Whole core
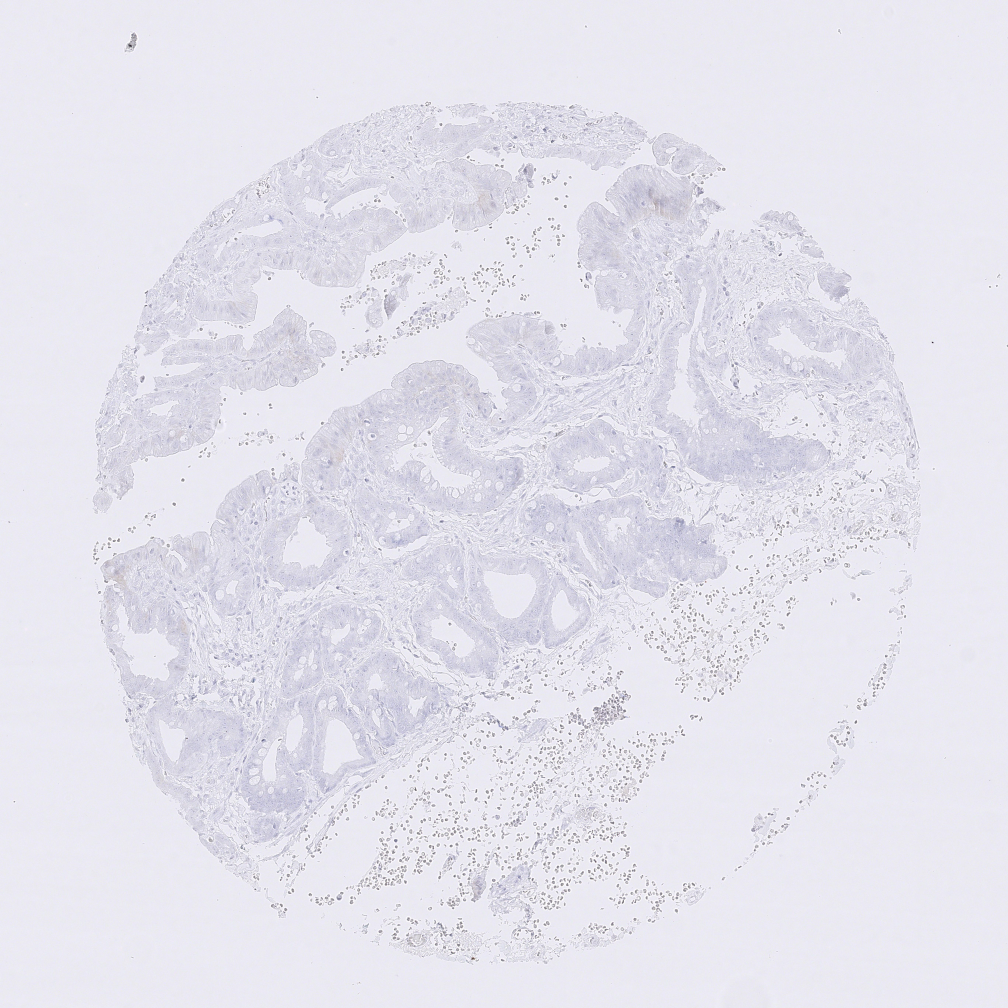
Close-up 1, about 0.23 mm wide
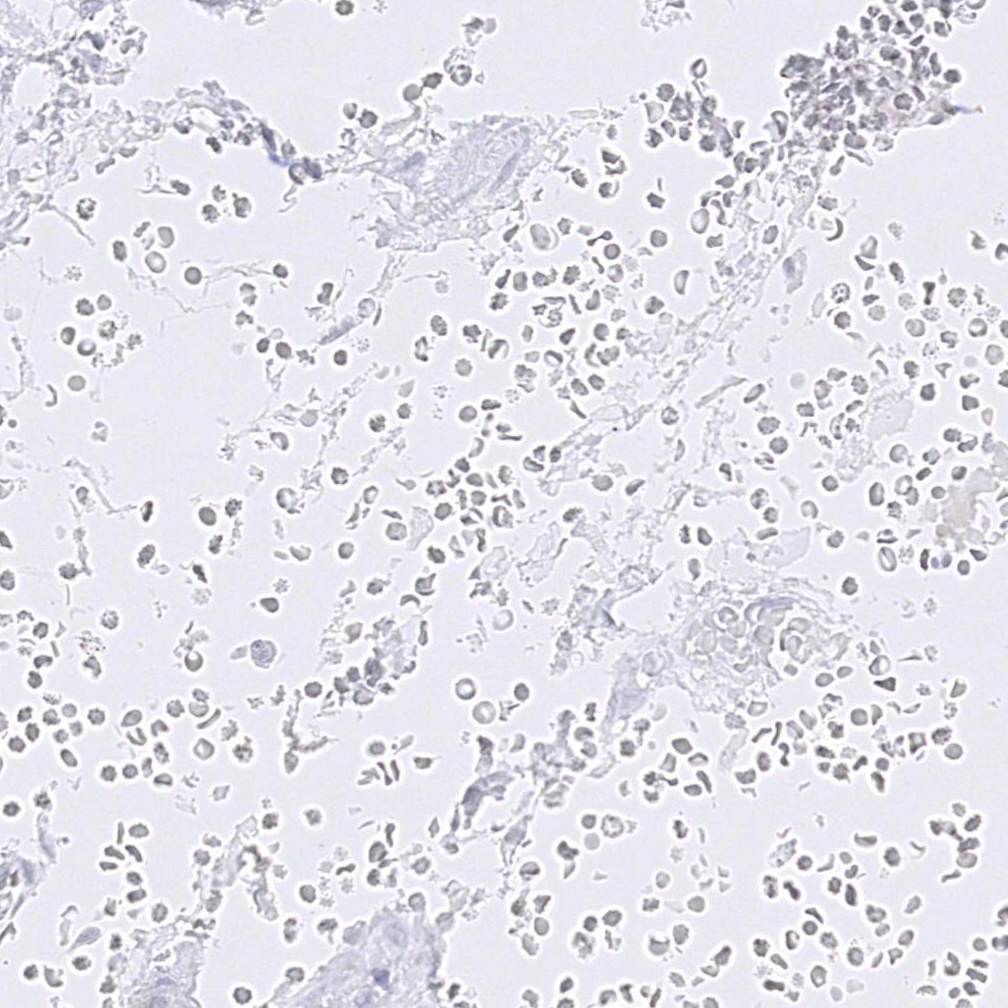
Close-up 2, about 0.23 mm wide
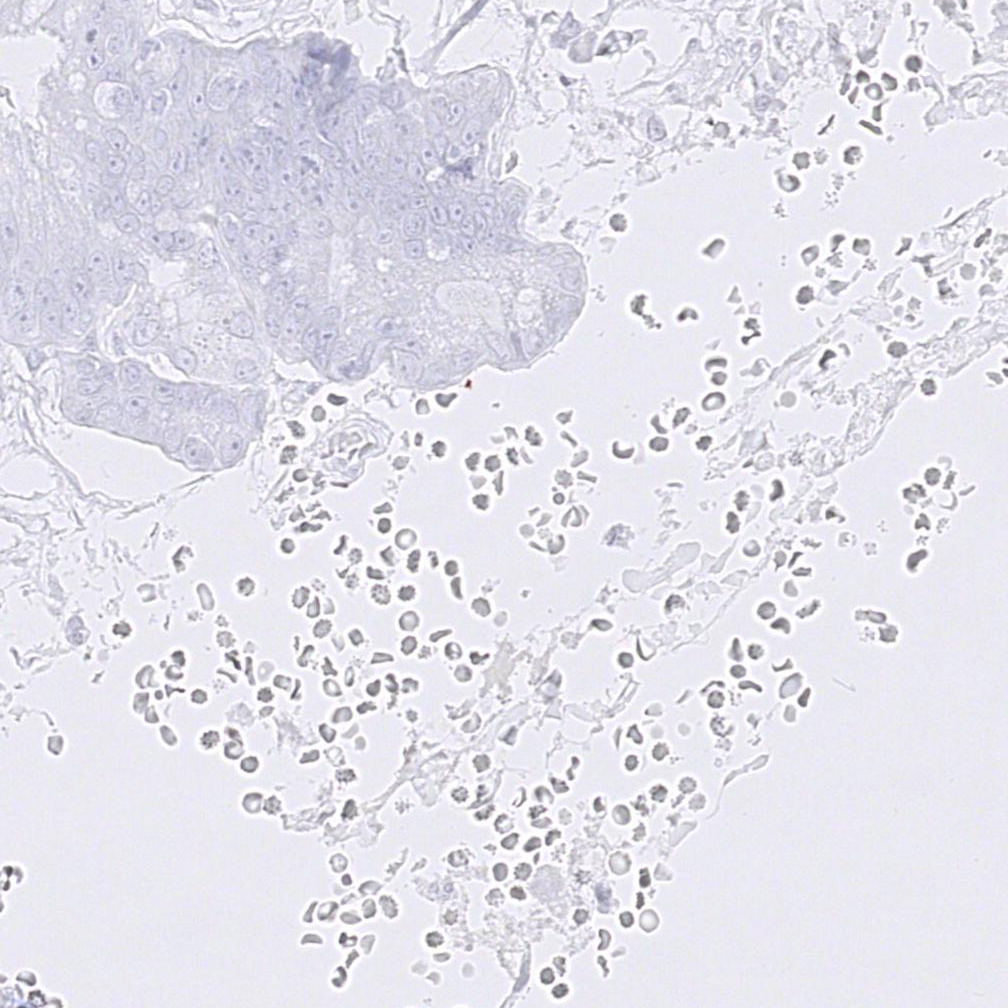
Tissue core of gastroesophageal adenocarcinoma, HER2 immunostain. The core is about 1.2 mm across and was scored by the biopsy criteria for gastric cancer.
HER2 score: 0
Interpretation: negative